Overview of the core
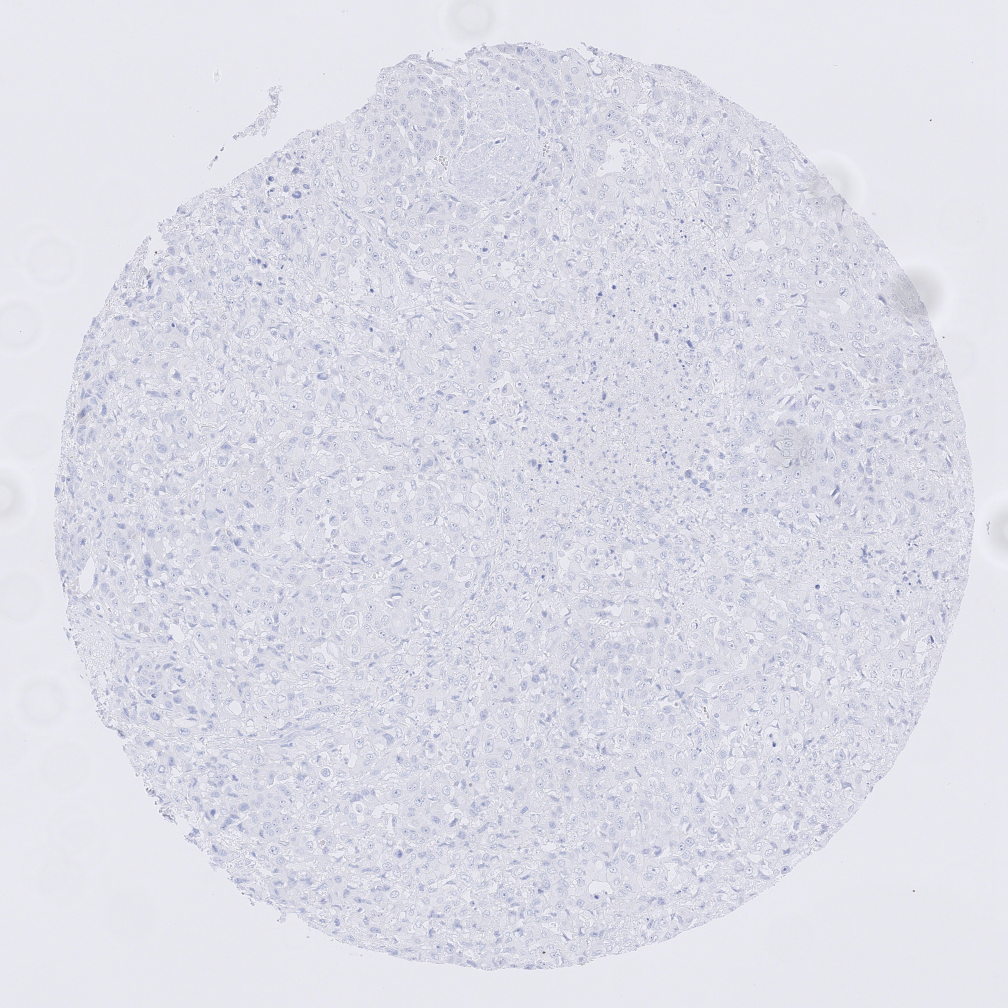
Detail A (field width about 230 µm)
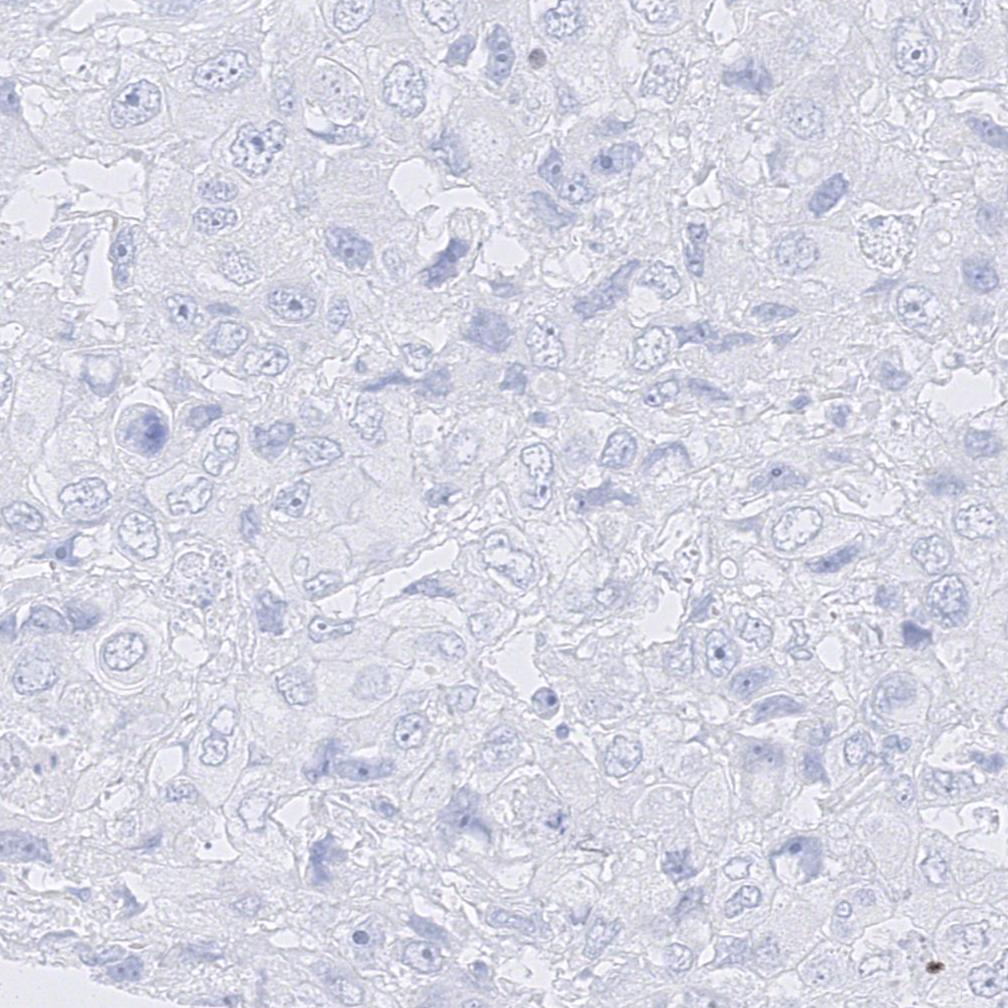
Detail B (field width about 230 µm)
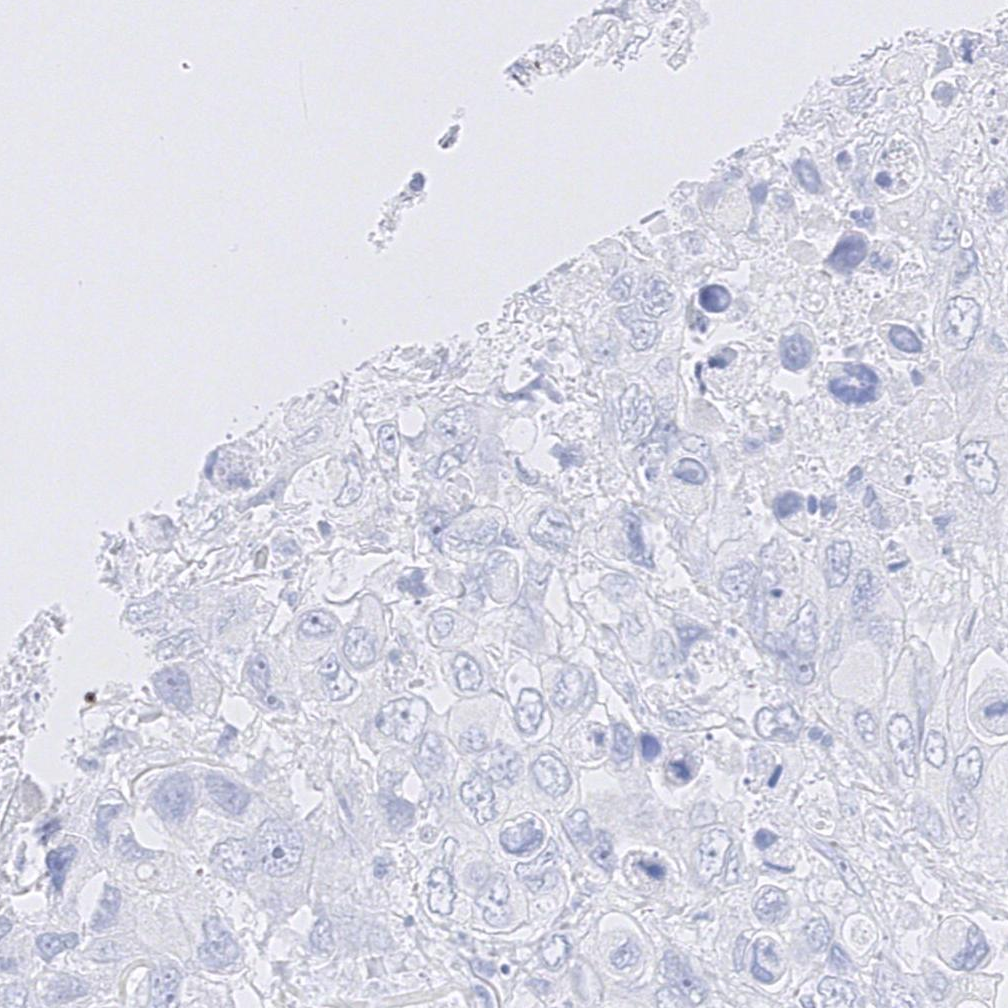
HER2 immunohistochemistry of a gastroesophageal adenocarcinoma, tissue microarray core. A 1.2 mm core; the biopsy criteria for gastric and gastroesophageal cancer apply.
HER2 status: negative.